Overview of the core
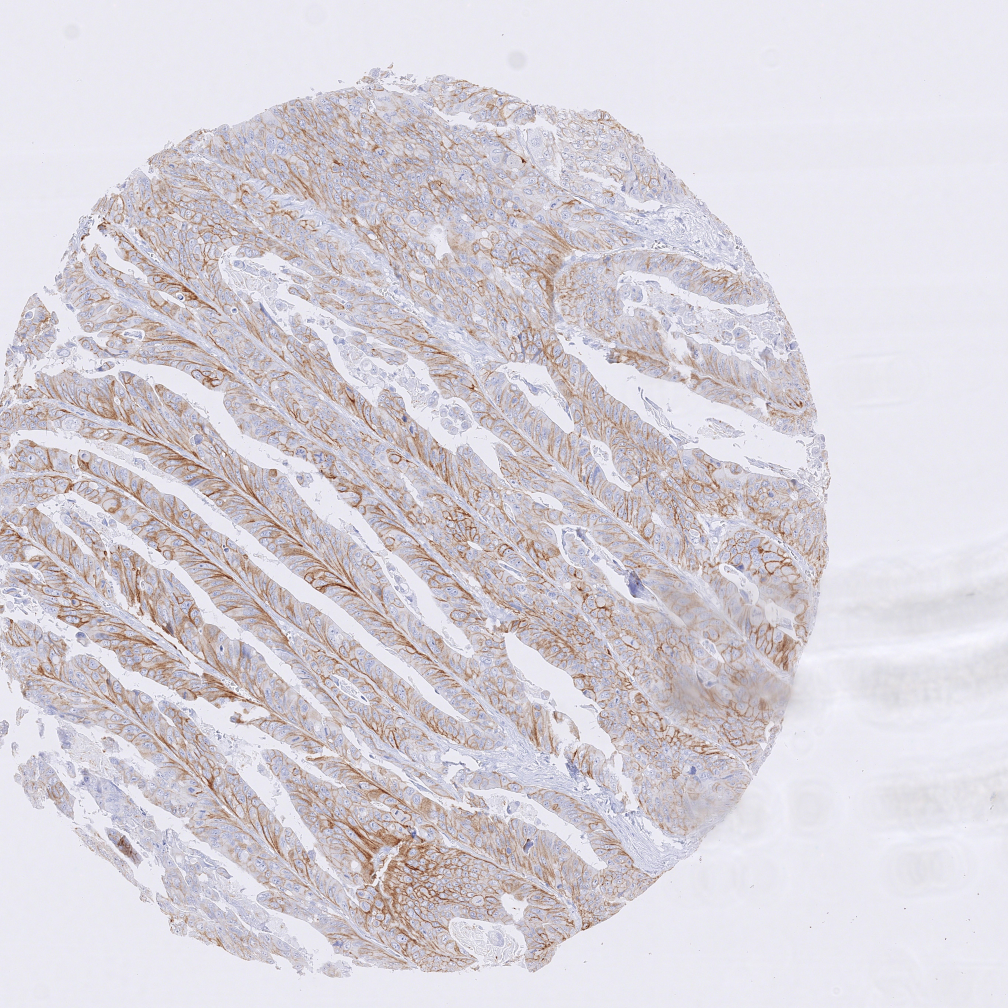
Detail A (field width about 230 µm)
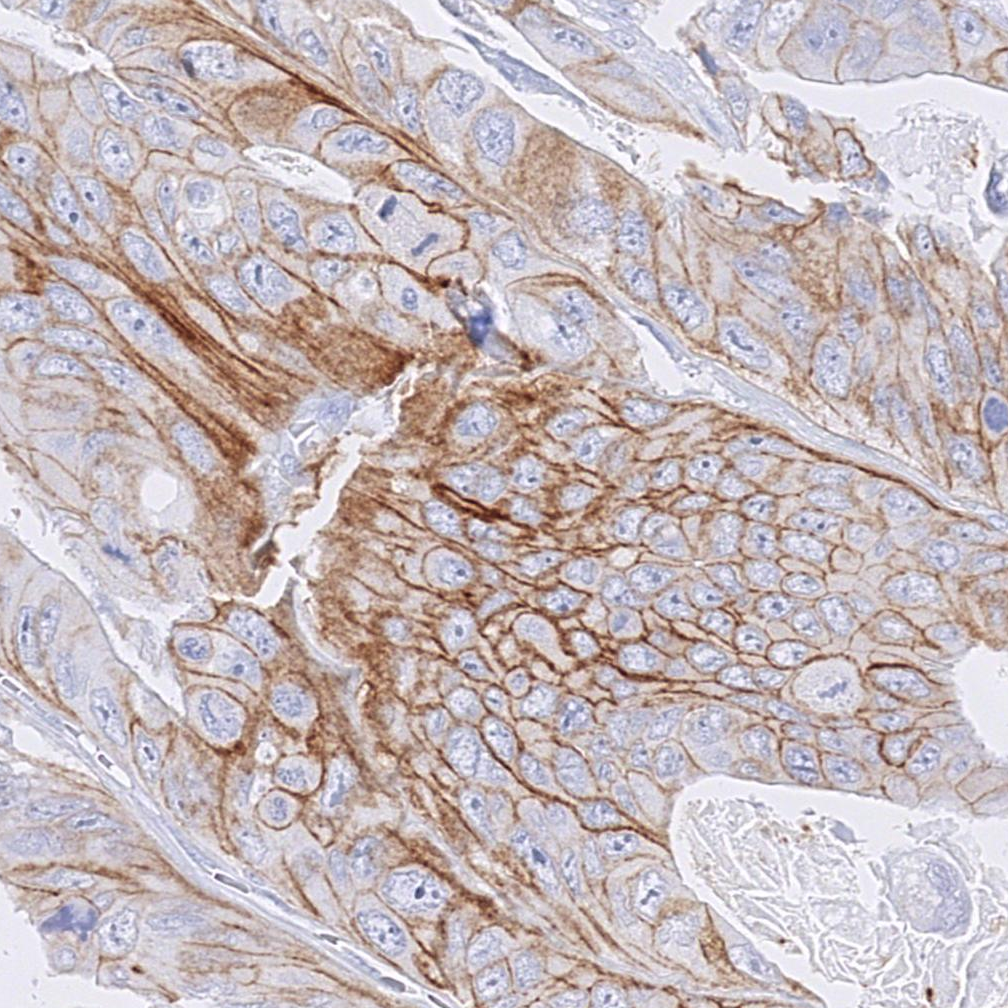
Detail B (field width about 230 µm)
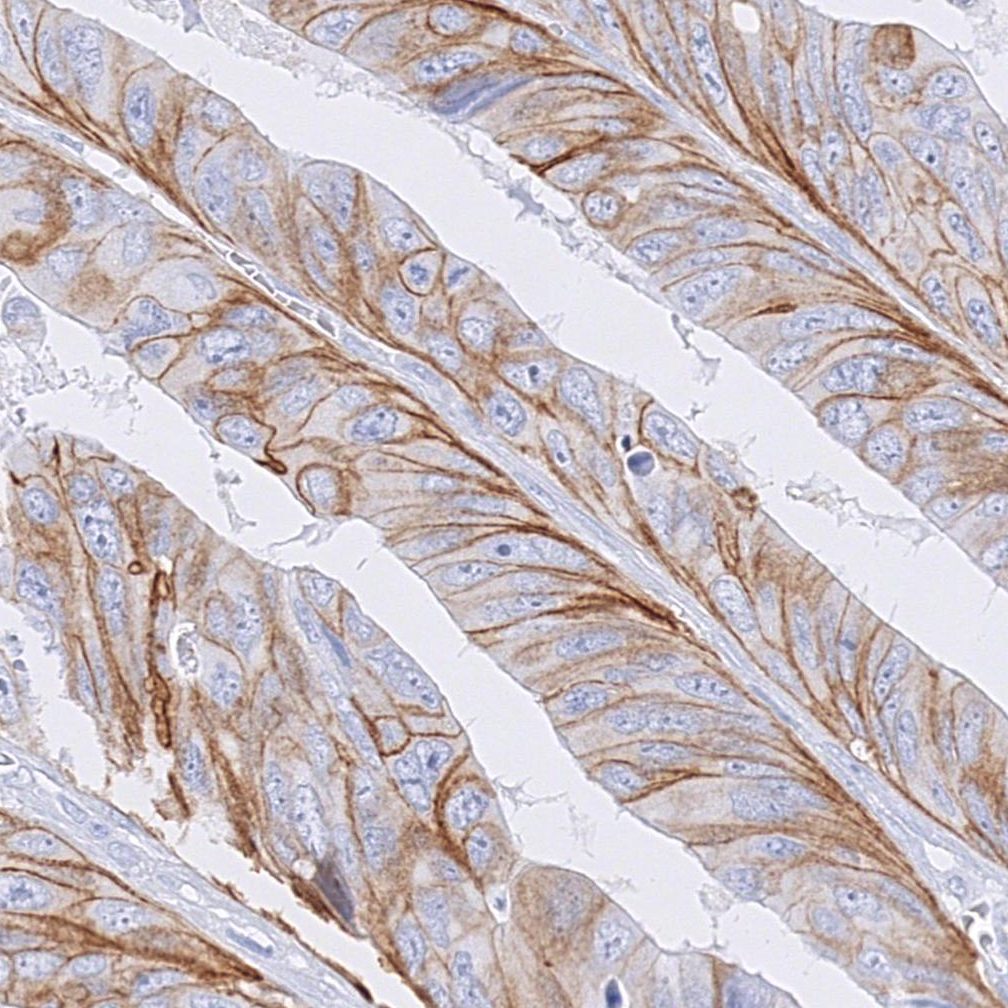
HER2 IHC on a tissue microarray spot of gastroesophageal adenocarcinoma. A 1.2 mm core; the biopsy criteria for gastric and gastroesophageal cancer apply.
Equivocal for HER2 by immunohistochemistry (score 2+).
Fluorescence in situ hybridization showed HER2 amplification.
The final HER2 status is positive.